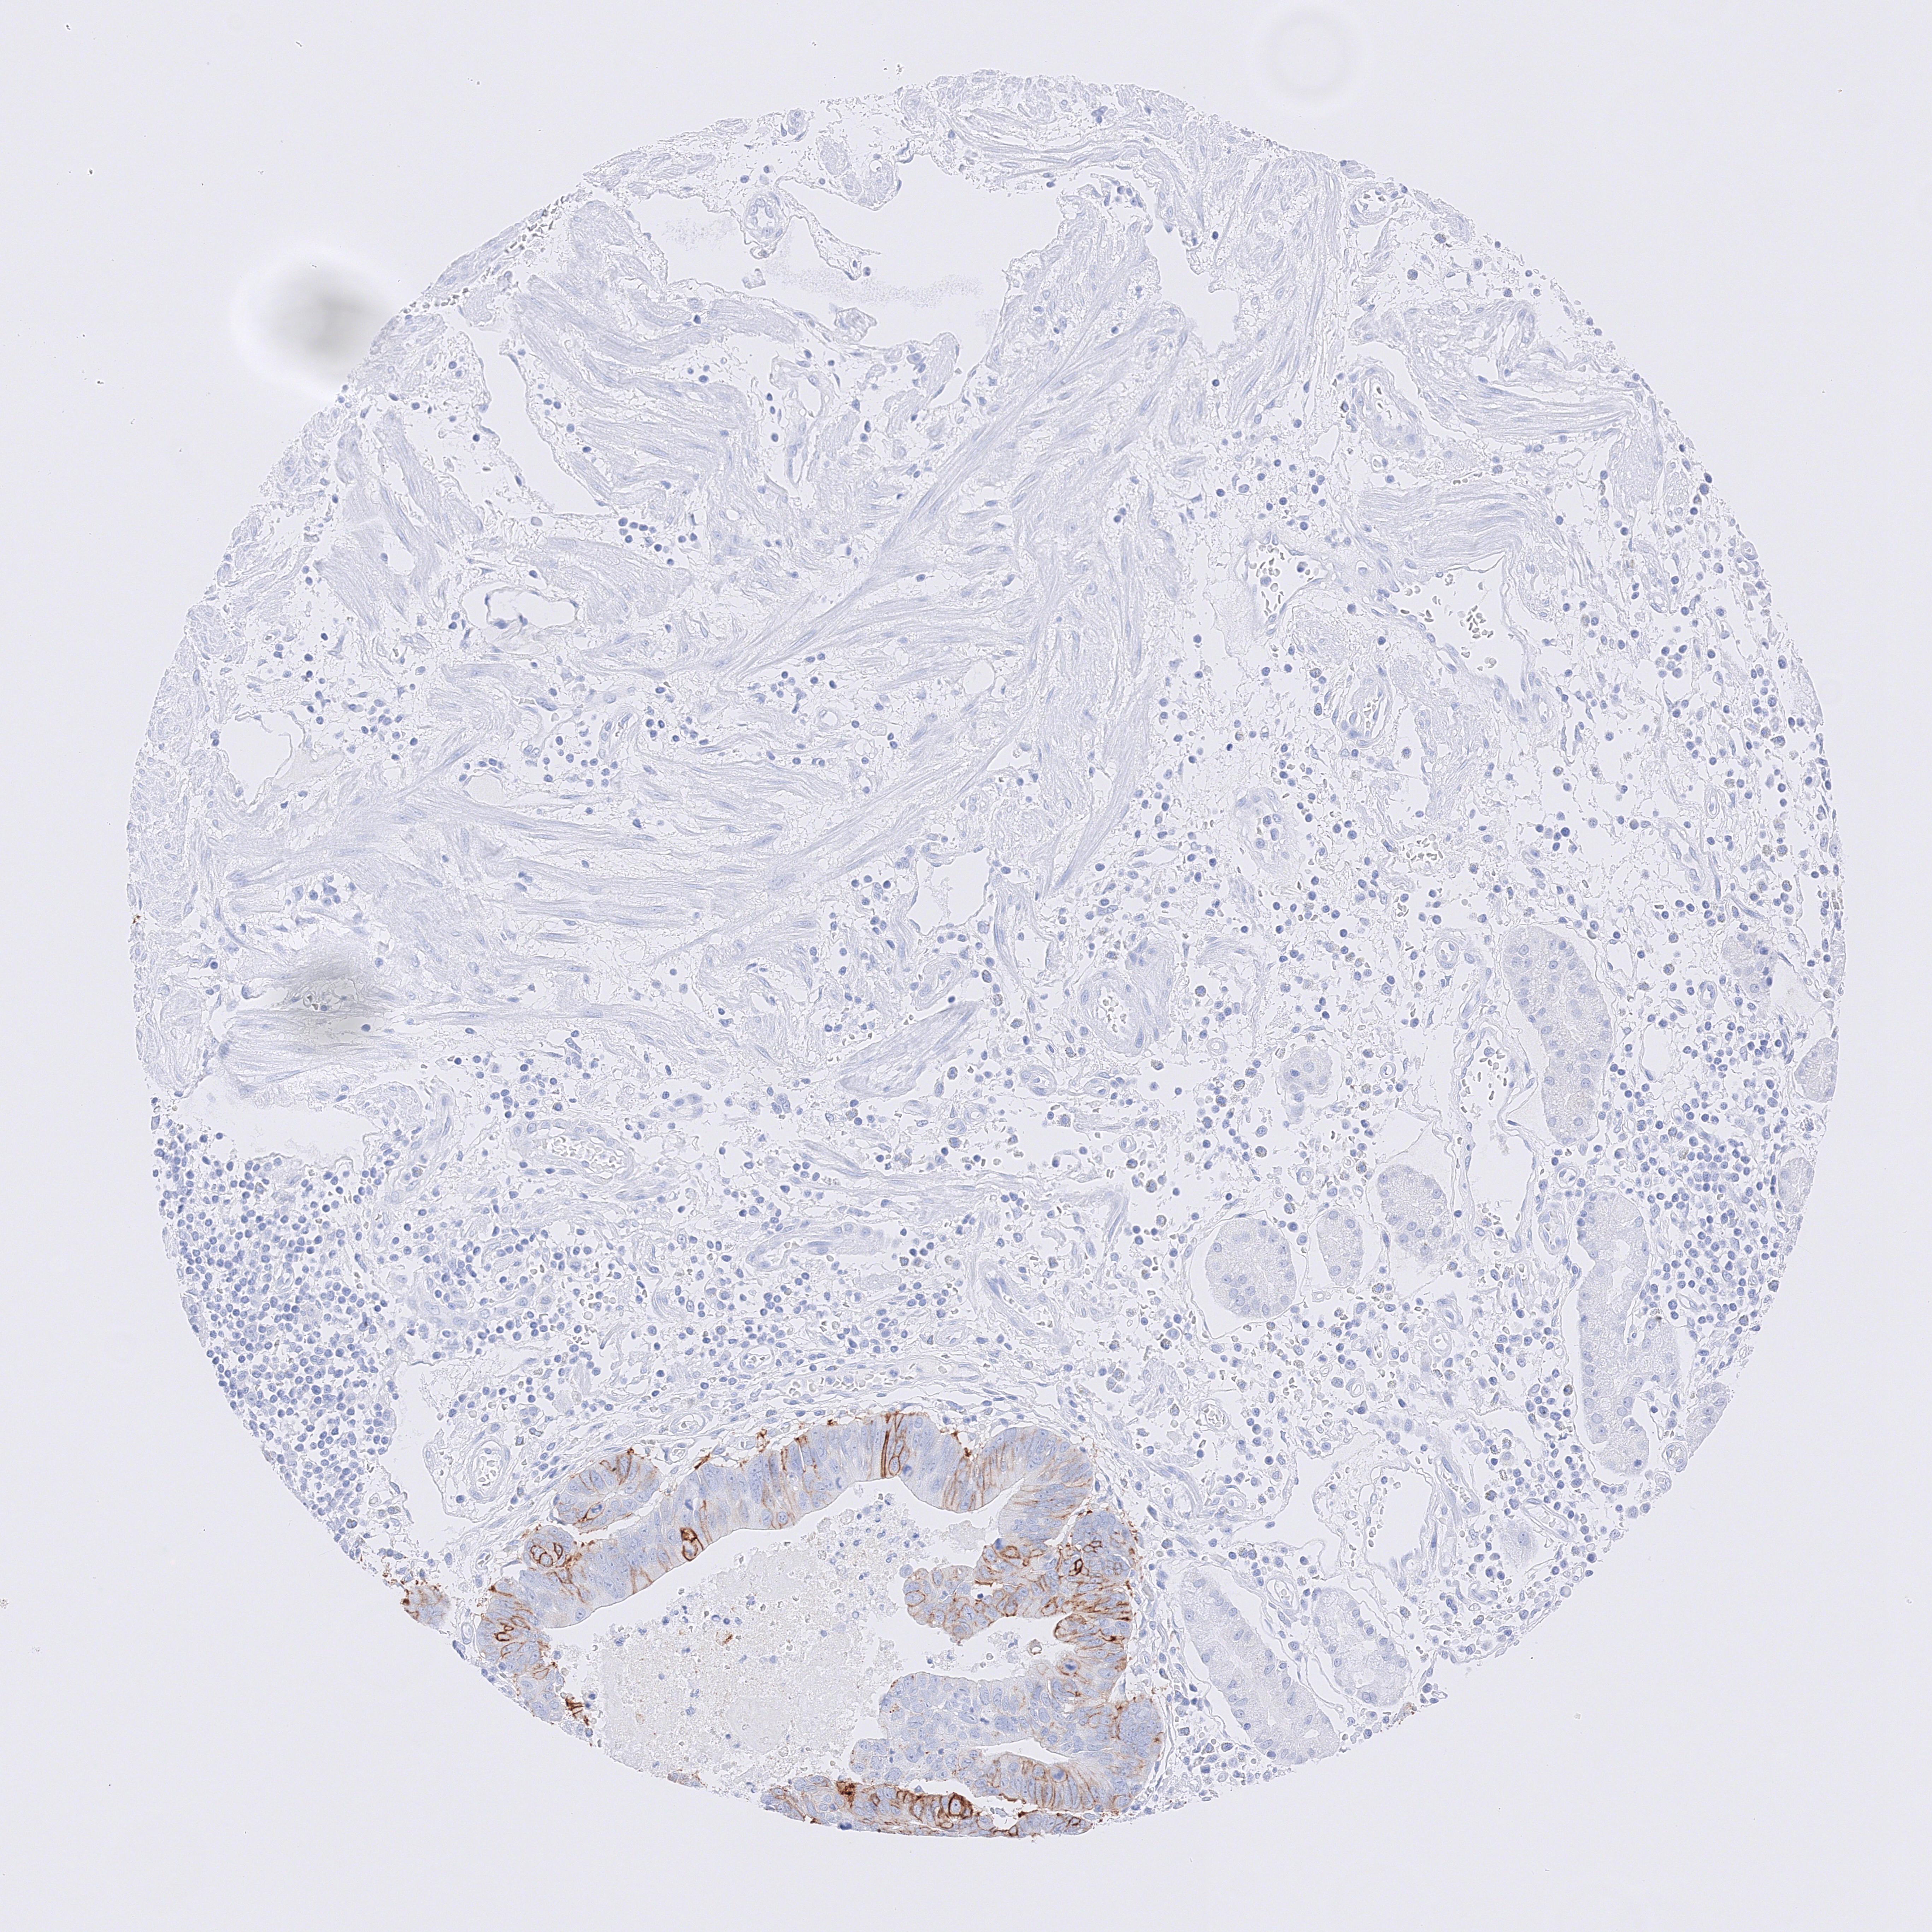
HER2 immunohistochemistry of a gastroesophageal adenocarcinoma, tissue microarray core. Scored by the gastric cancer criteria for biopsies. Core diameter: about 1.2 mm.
HER2 IHC score: 3+
Interpretation: positive